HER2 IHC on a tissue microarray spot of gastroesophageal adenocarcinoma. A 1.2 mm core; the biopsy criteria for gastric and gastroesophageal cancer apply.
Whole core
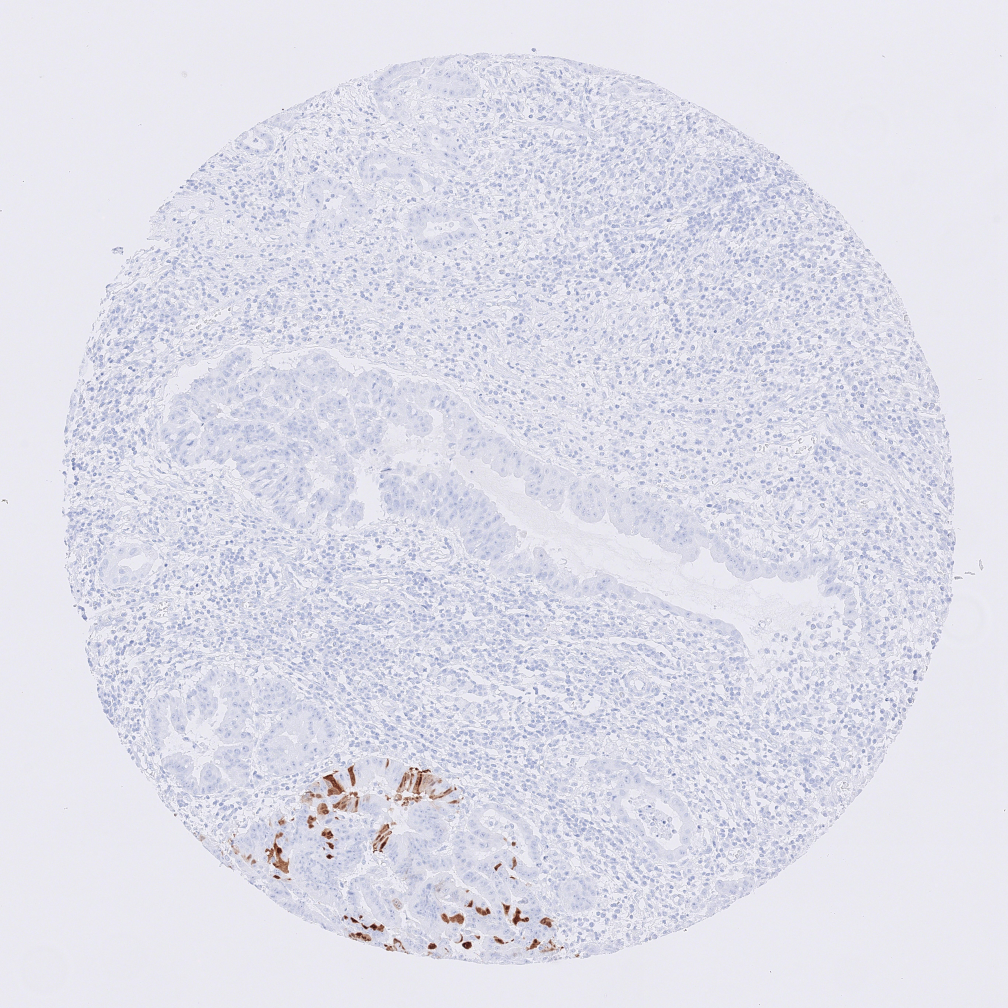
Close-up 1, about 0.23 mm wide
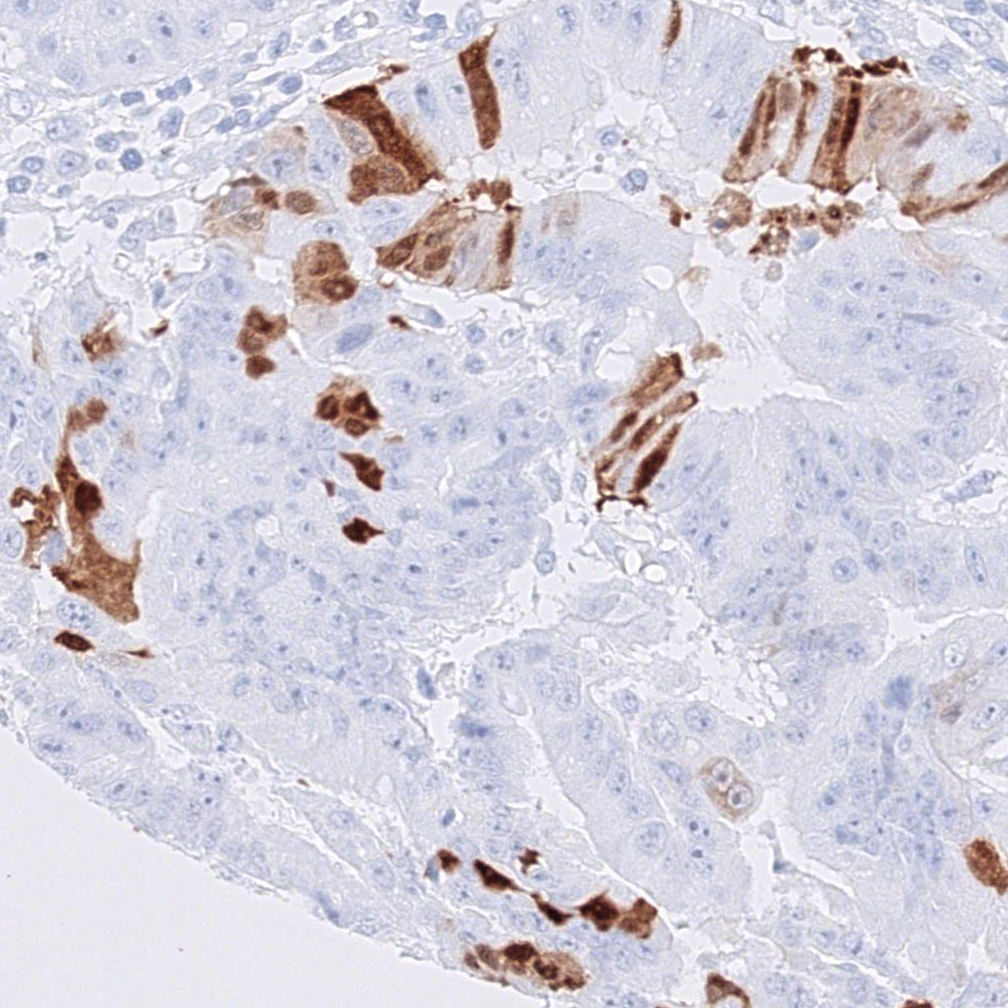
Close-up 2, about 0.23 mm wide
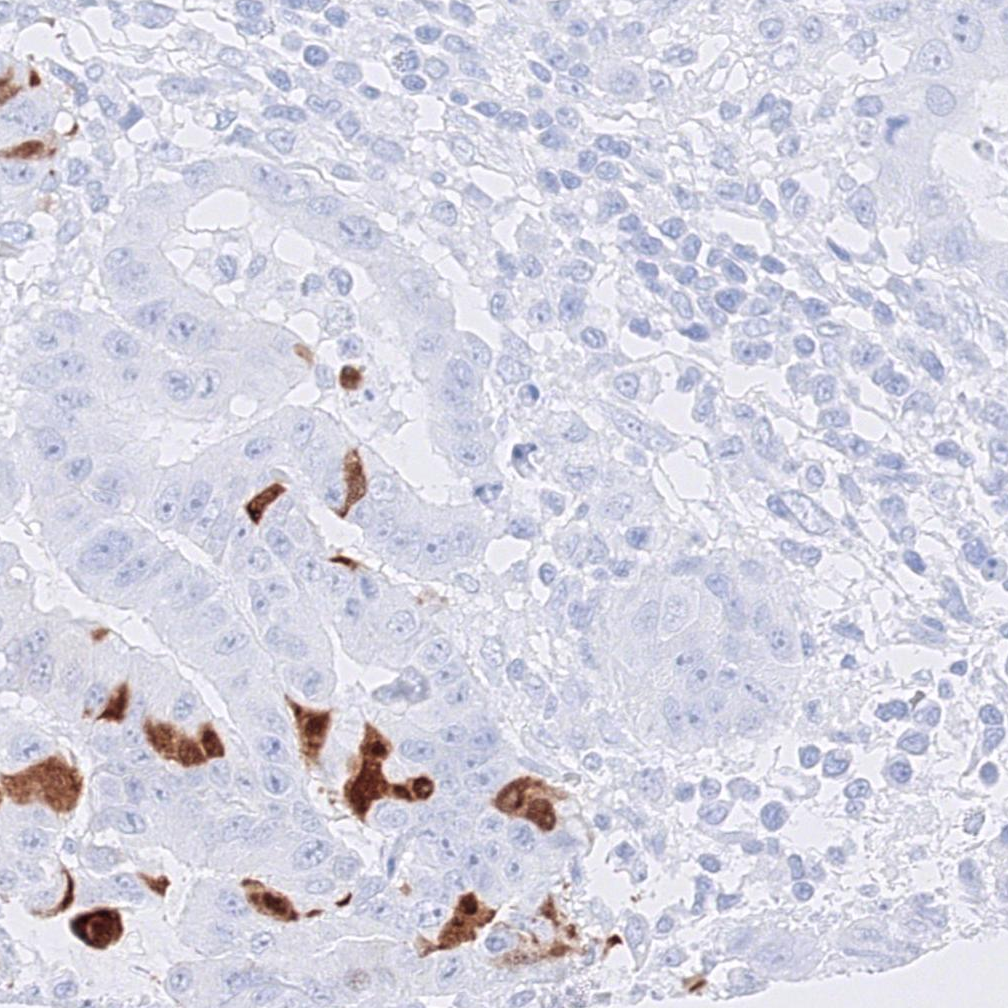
Negative for HER2 by immunohistochemistry (score 1+).